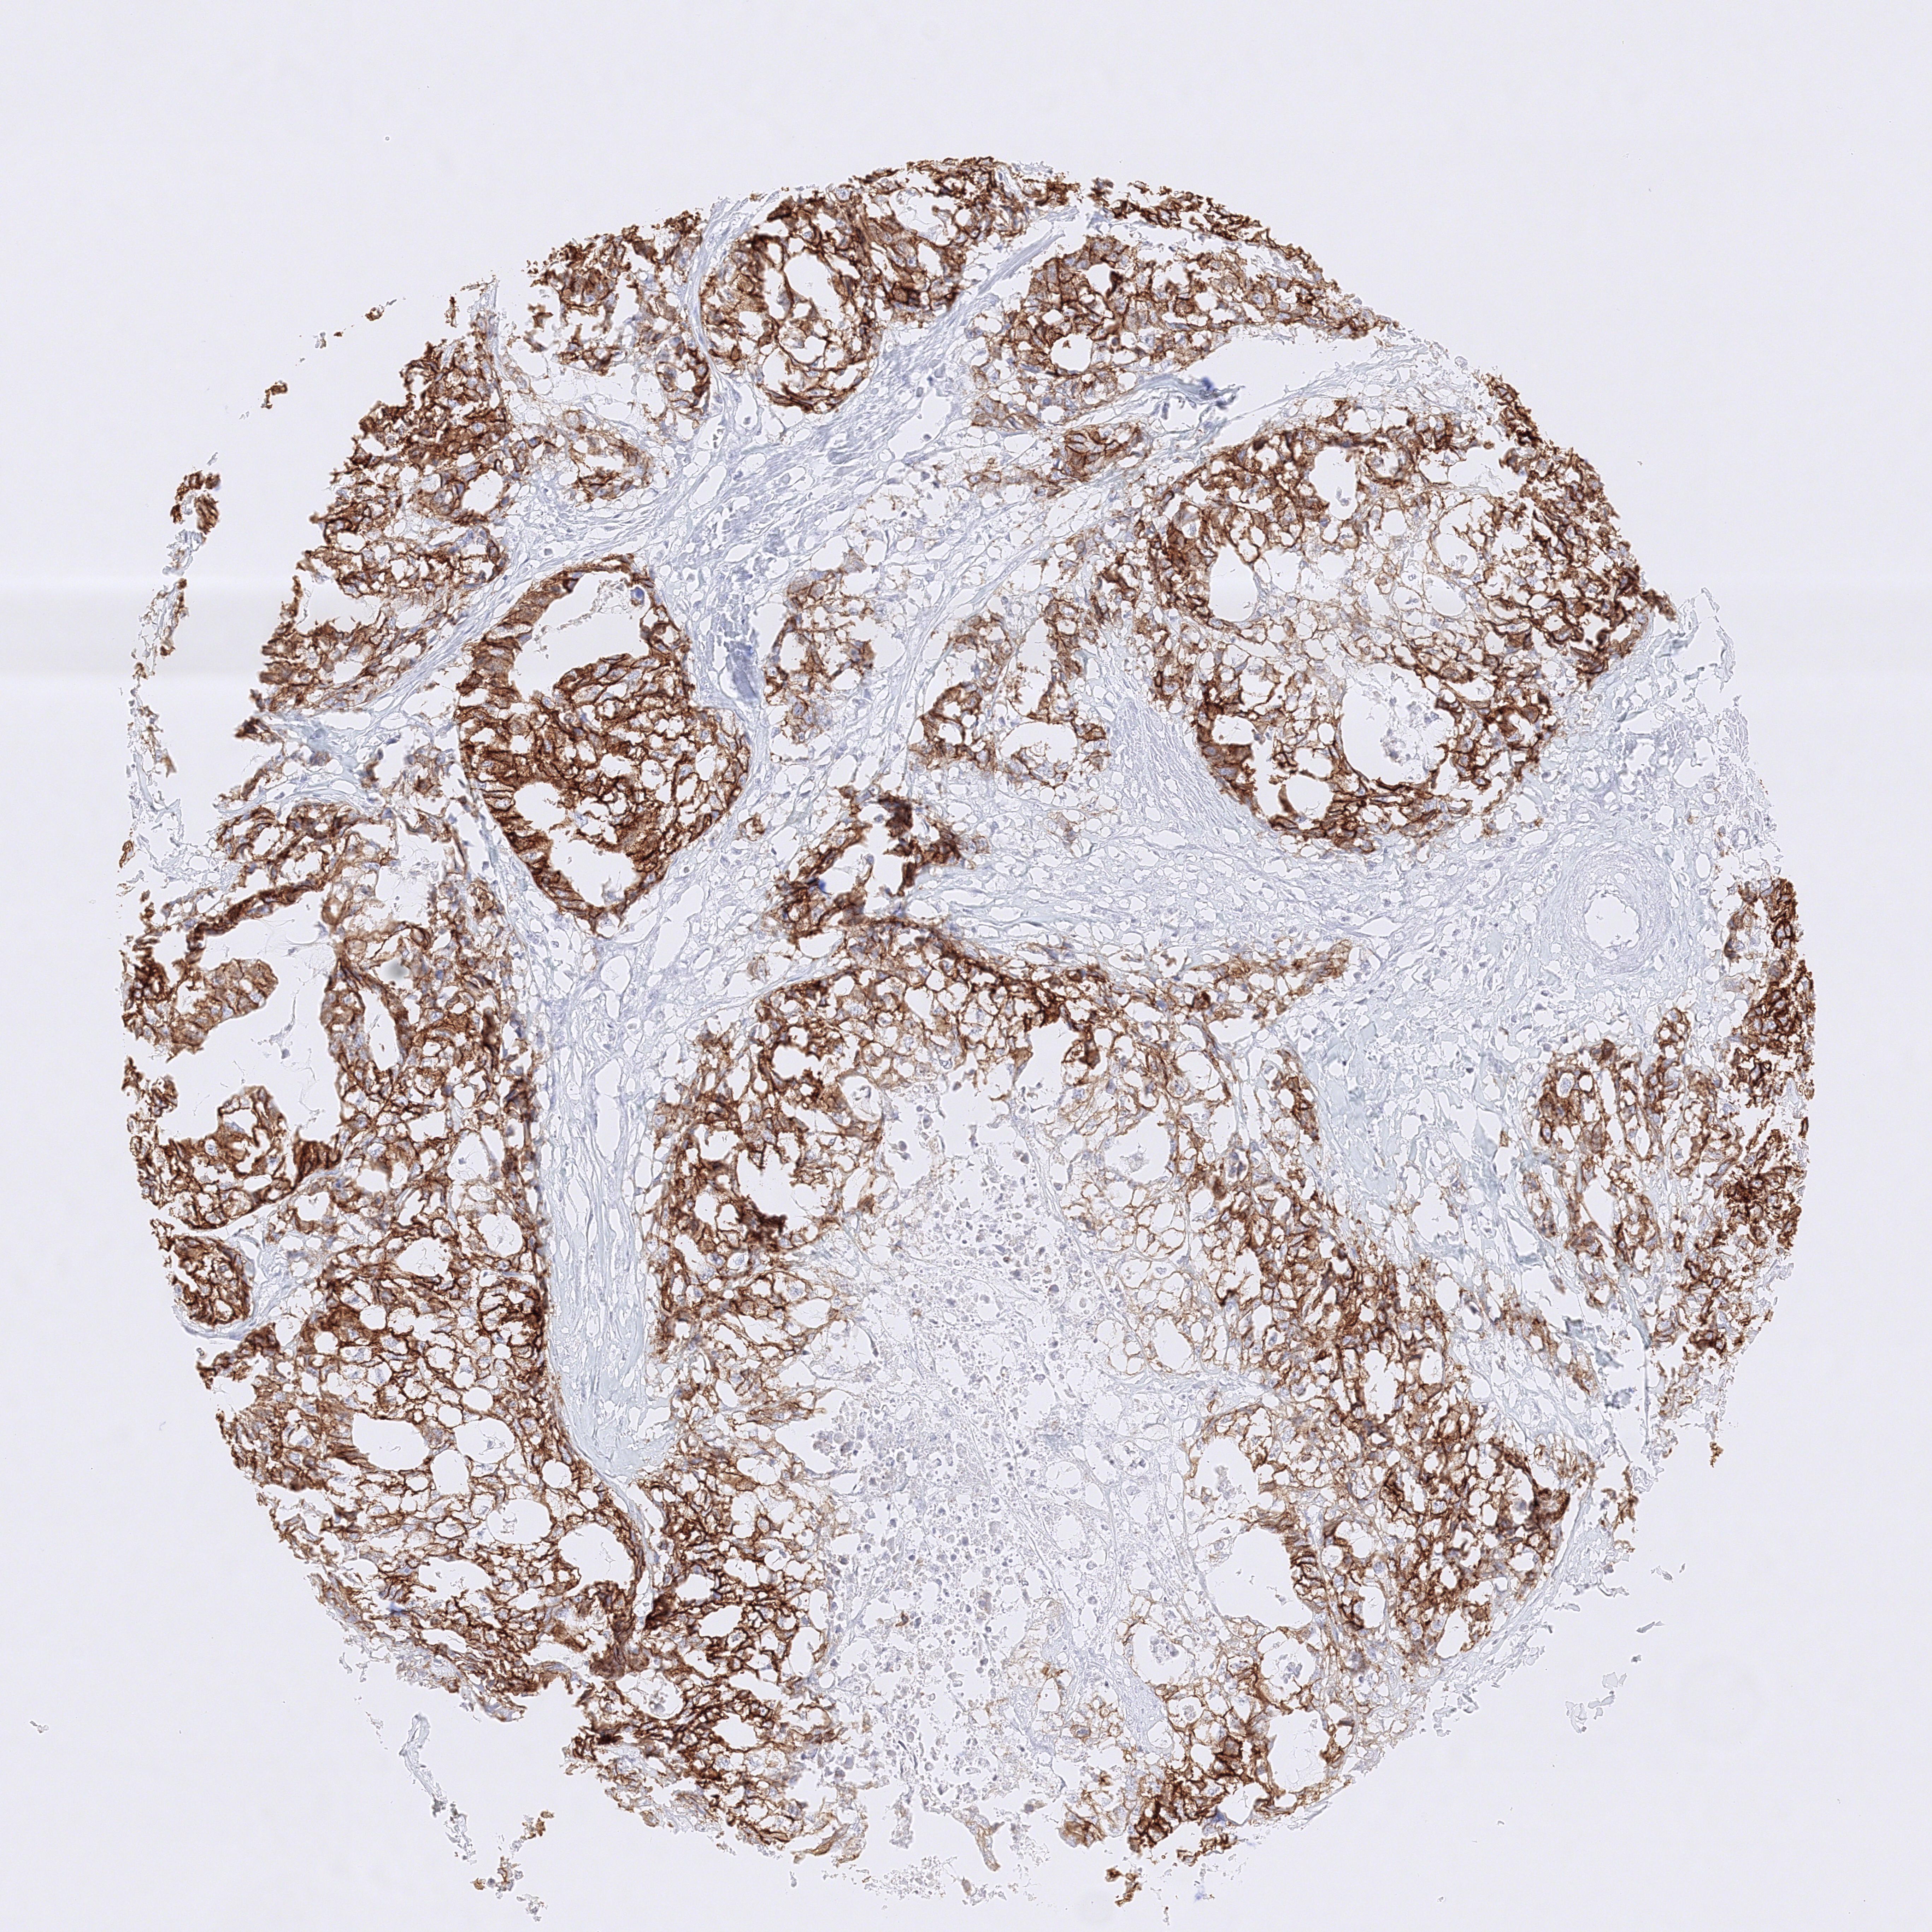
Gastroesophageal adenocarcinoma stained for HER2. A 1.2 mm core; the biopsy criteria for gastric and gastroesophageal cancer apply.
HER2 score: 3+ (positive).